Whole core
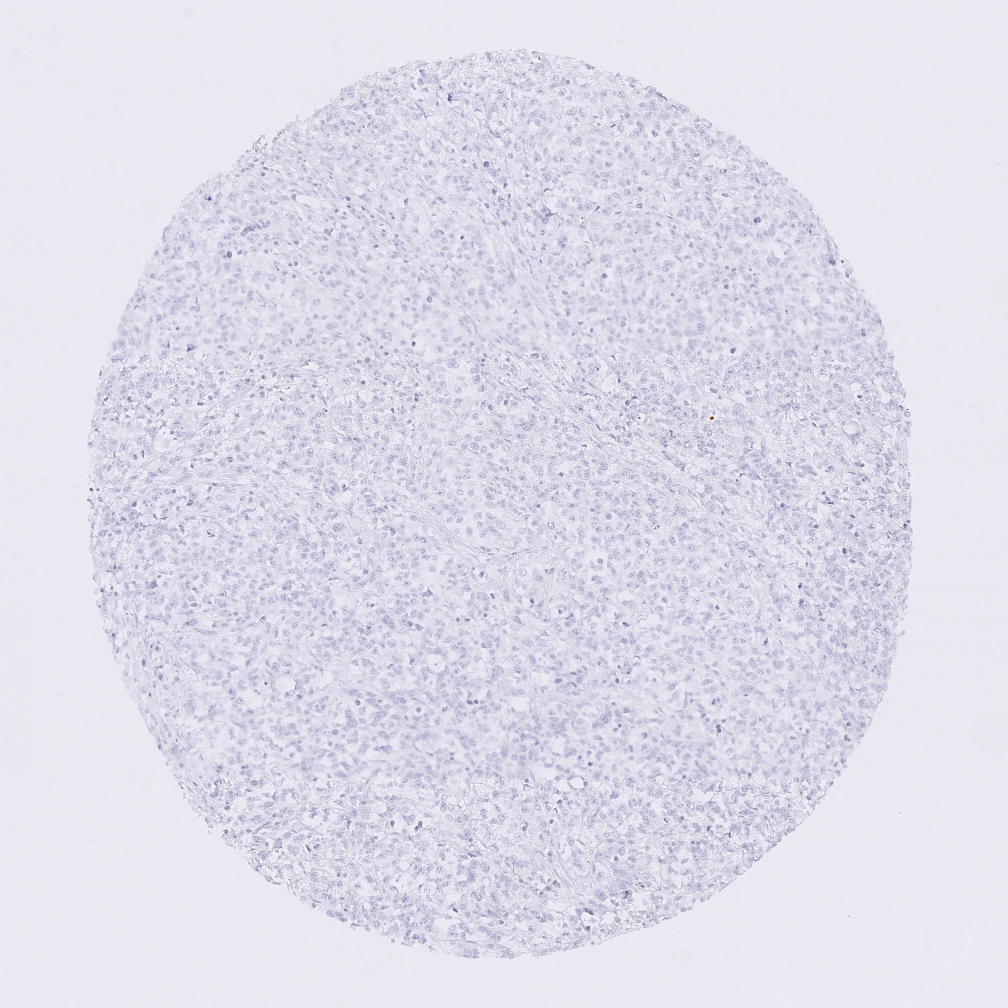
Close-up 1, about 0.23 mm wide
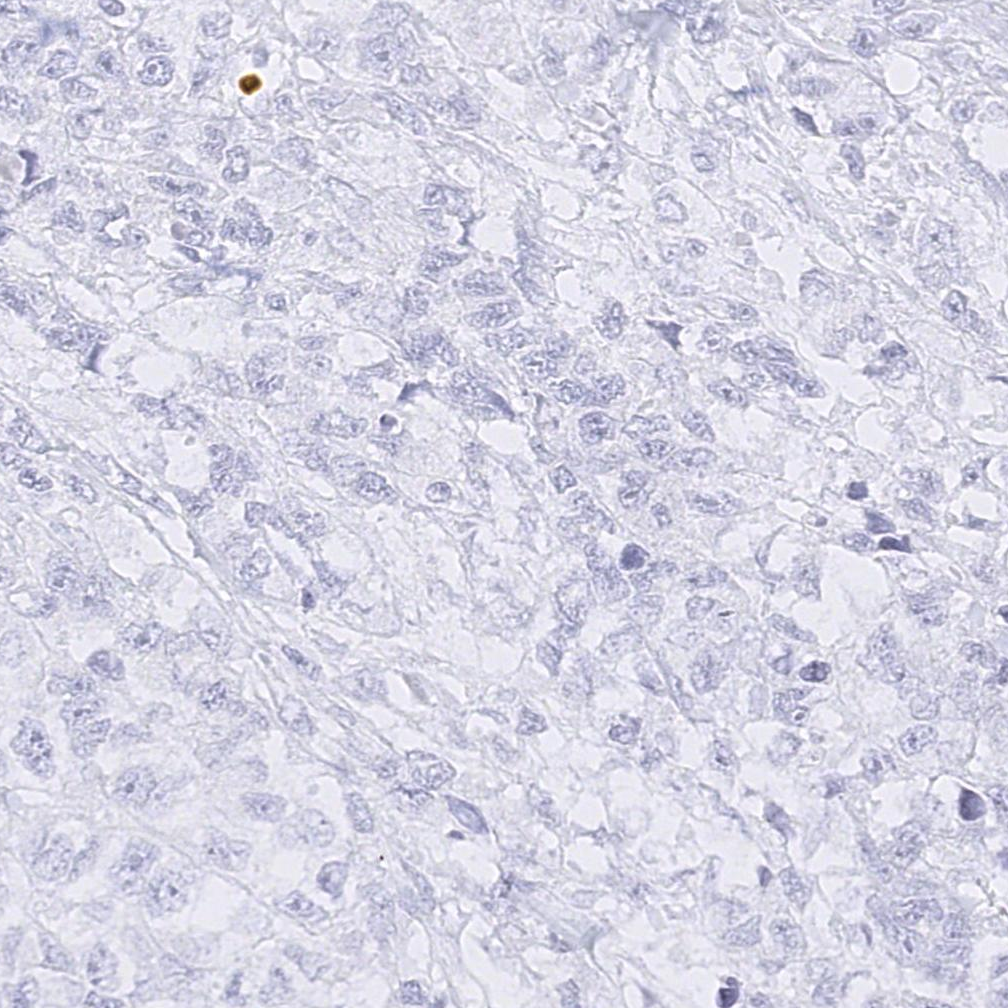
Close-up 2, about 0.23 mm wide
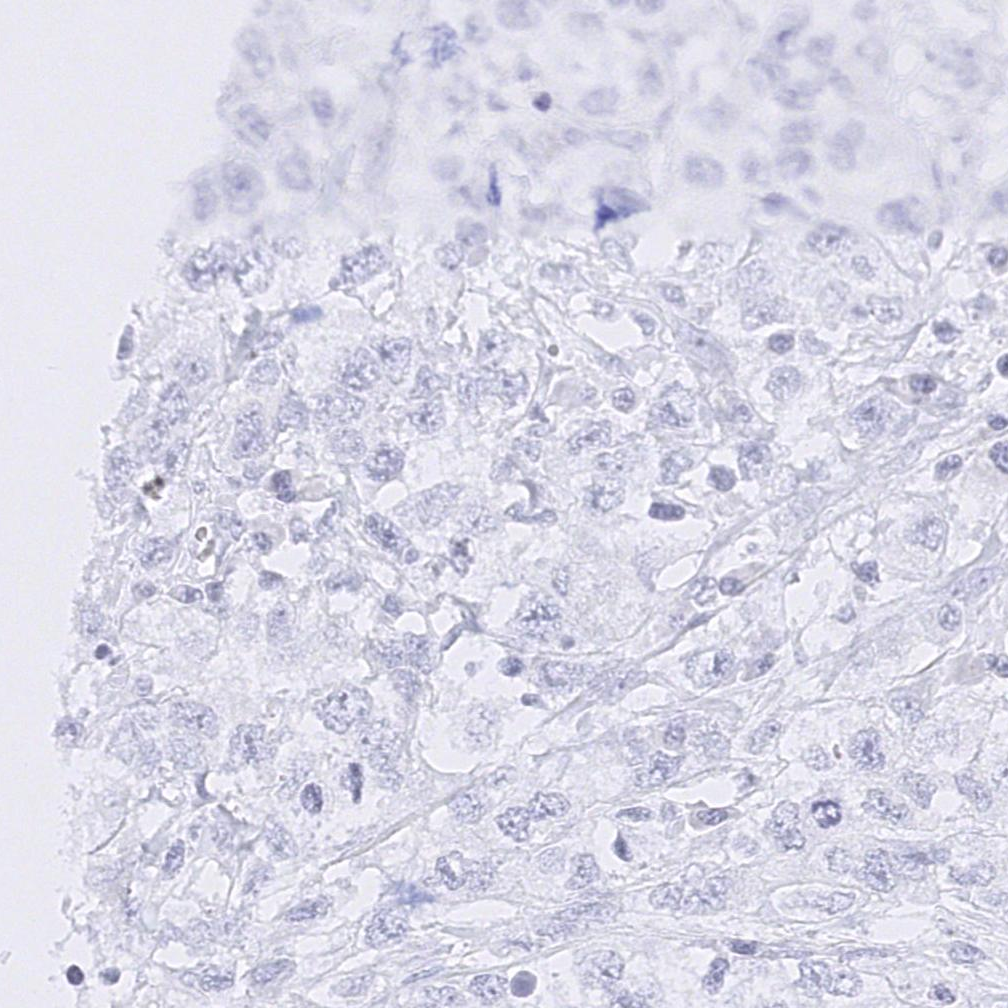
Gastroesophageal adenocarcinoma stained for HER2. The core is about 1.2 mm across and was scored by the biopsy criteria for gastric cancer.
HER2 IHC score 0, defined as no group of 5 or more tumor cells with membrane staining. The result is negative.